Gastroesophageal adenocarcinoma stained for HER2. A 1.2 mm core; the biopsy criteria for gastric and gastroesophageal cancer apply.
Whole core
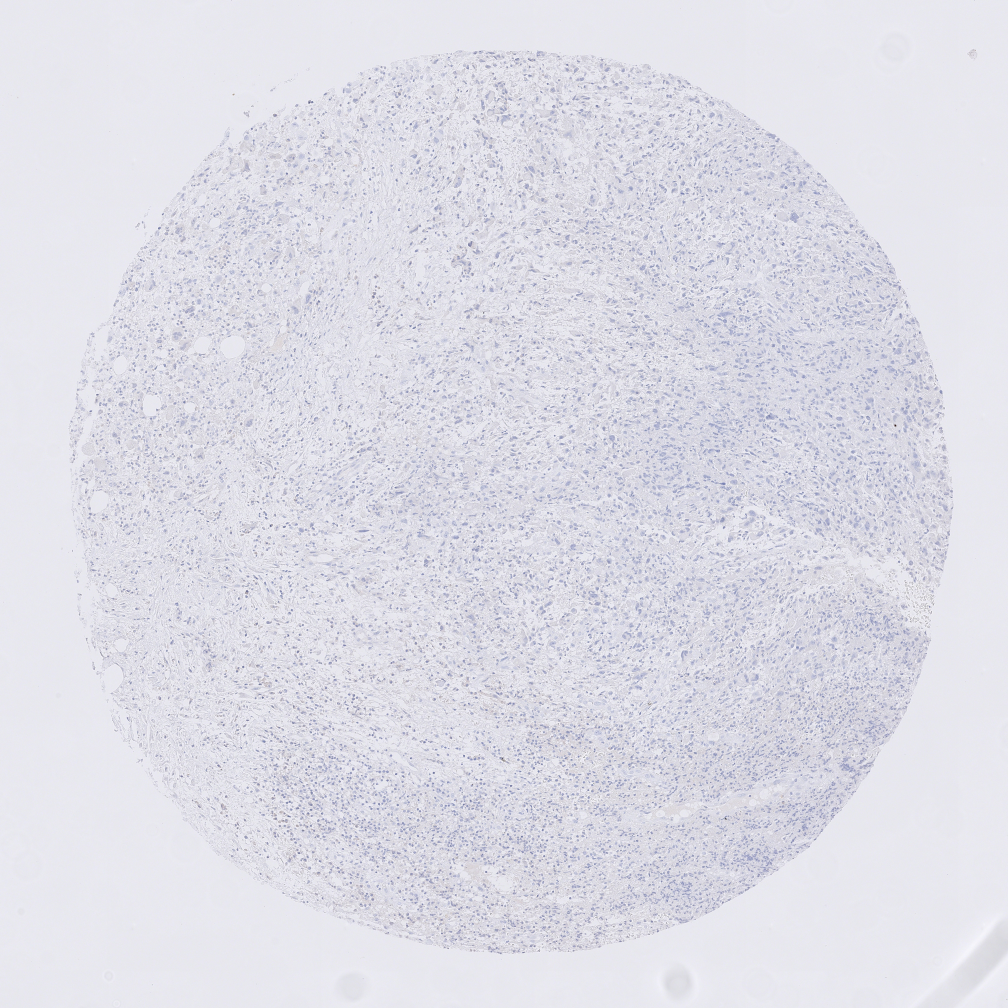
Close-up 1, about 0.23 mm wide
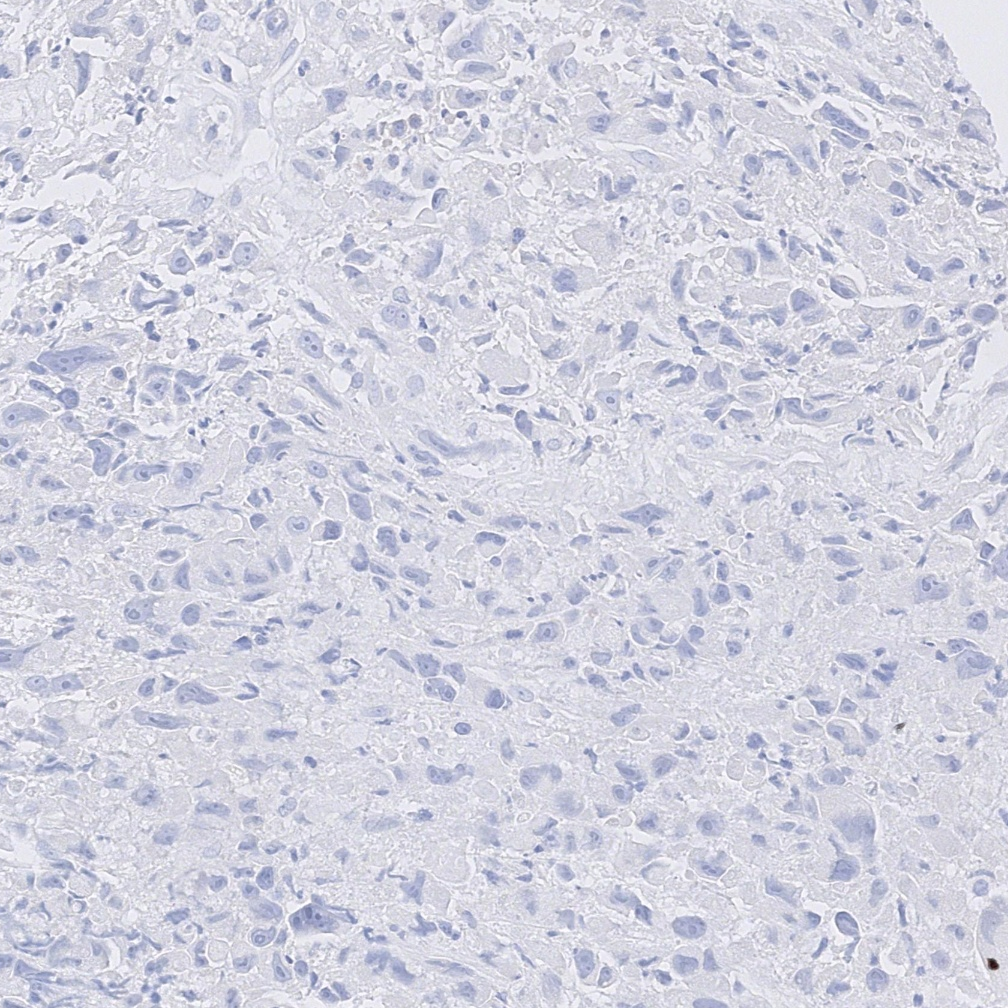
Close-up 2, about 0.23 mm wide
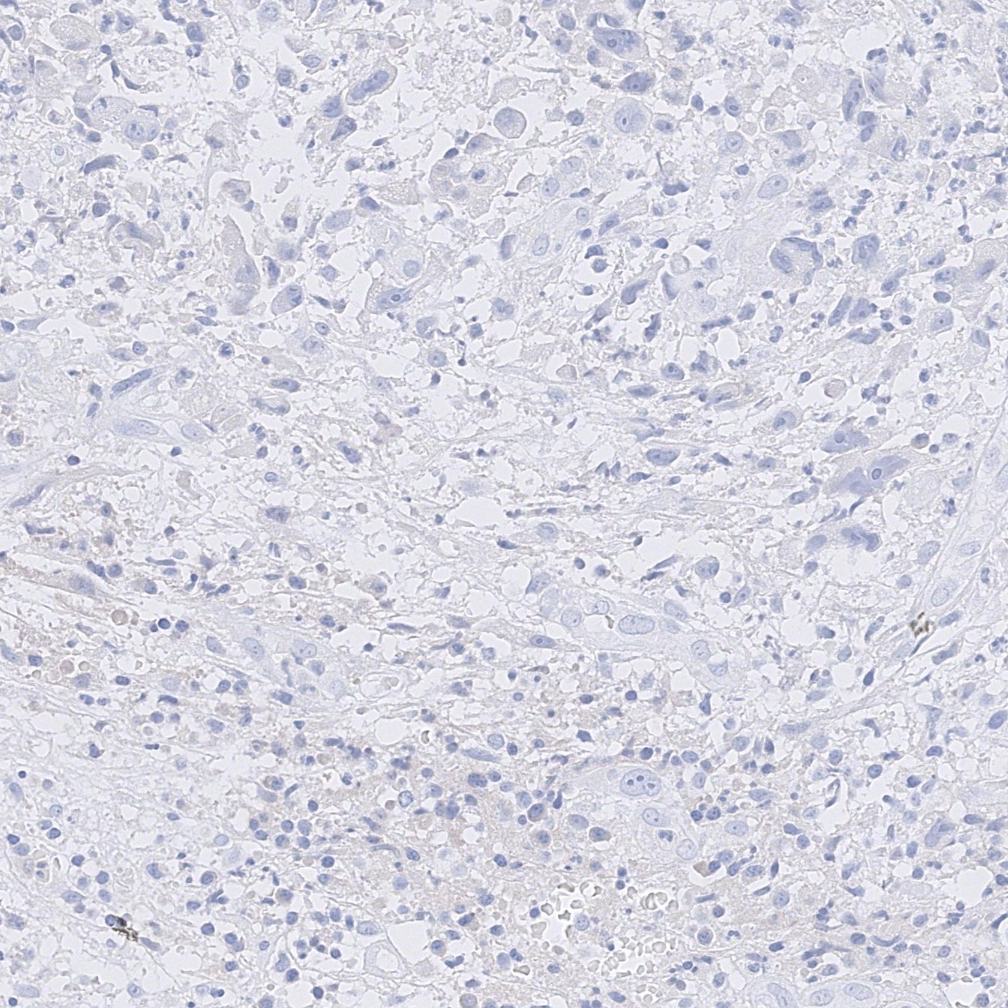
{"her2_status": "negative"}